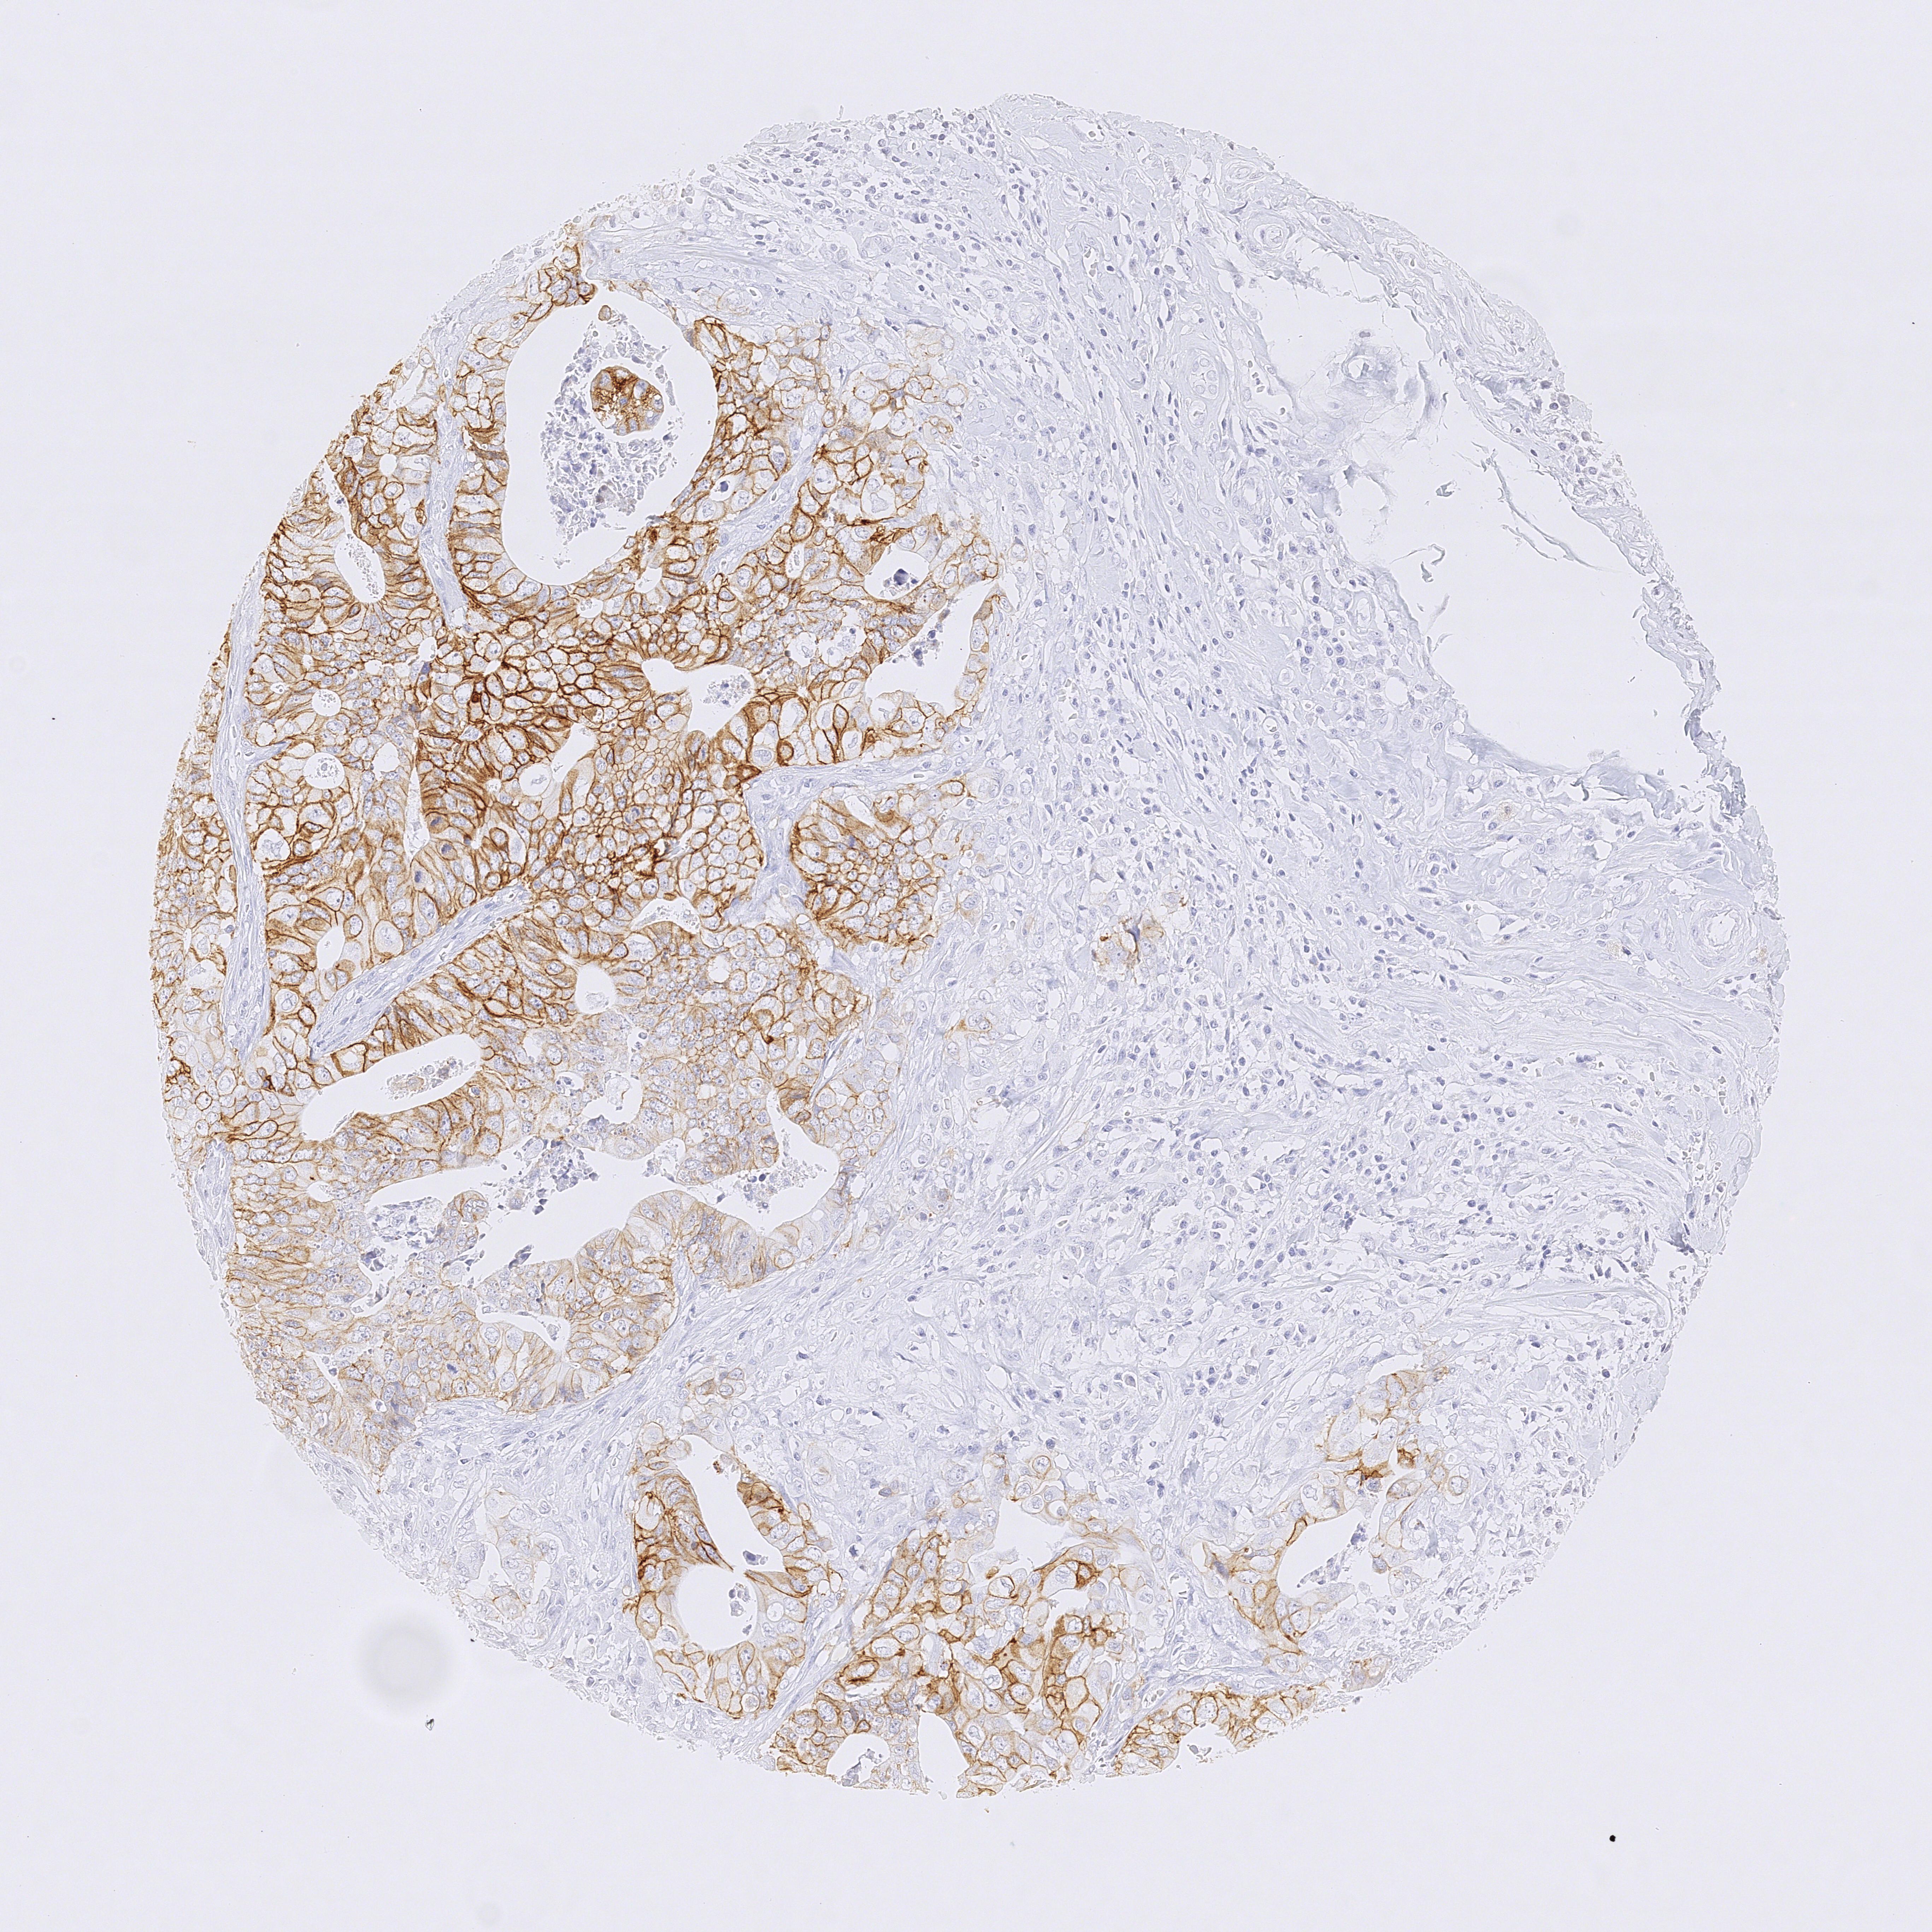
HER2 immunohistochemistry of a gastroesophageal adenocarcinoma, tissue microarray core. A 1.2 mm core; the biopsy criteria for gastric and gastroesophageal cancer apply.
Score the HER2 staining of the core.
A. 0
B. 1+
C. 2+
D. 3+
D. 3+